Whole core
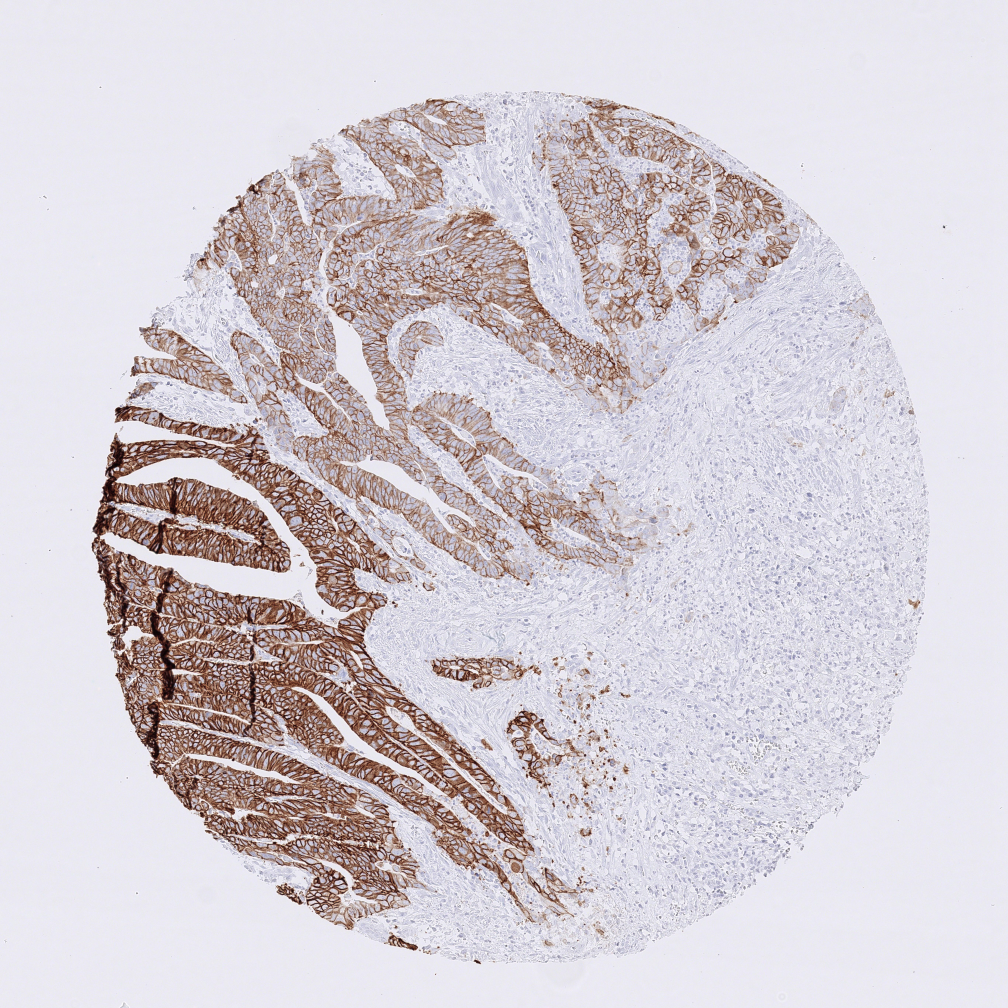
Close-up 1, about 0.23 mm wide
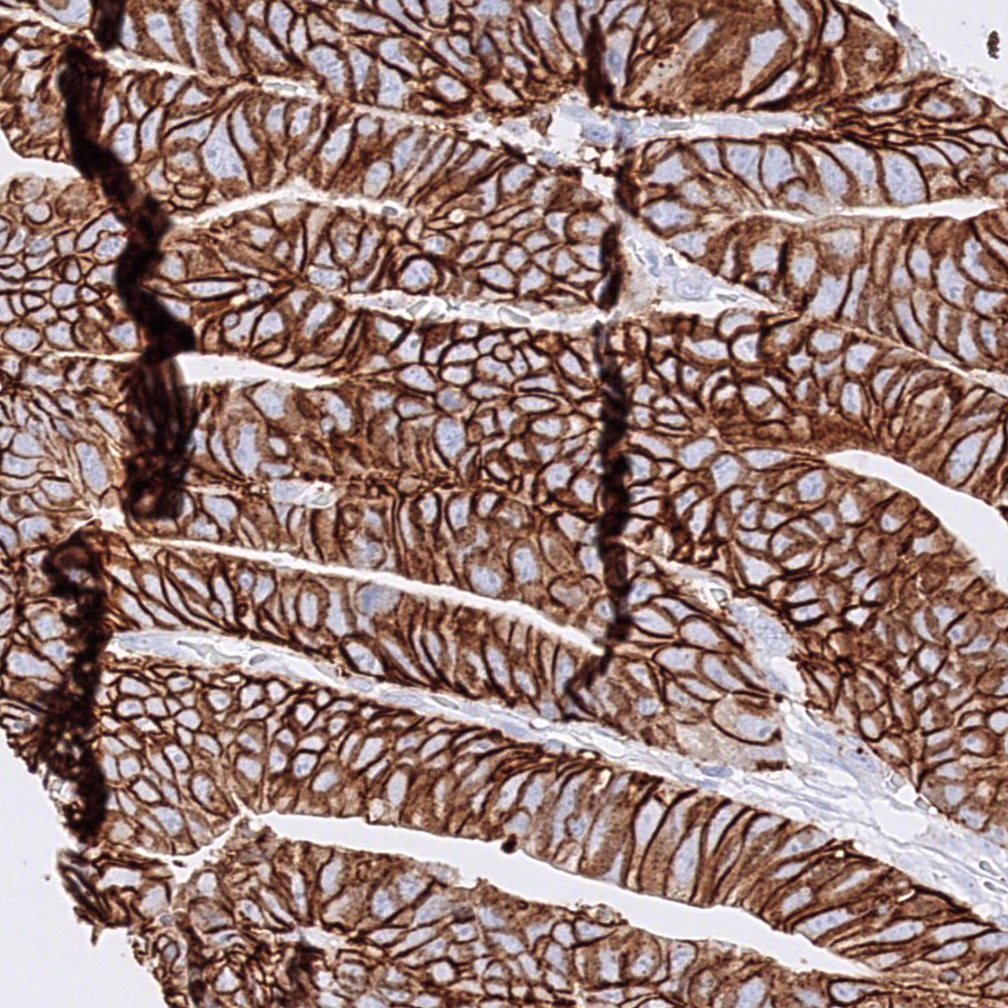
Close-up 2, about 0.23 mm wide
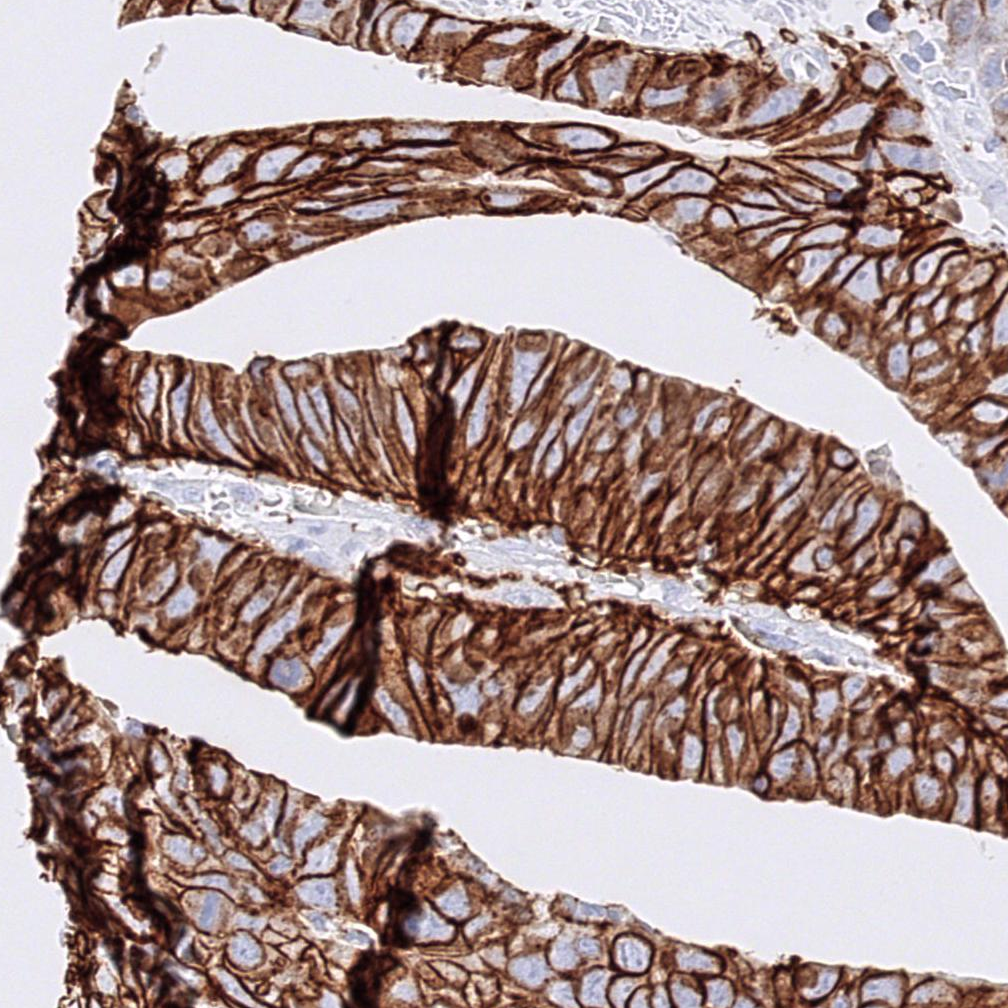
Tissue core of gastroesophageal adenocarcinoma, HER2 immunostain.
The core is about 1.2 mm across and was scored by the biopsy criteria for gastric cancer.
IHC score: 3+
Interpretation: positive